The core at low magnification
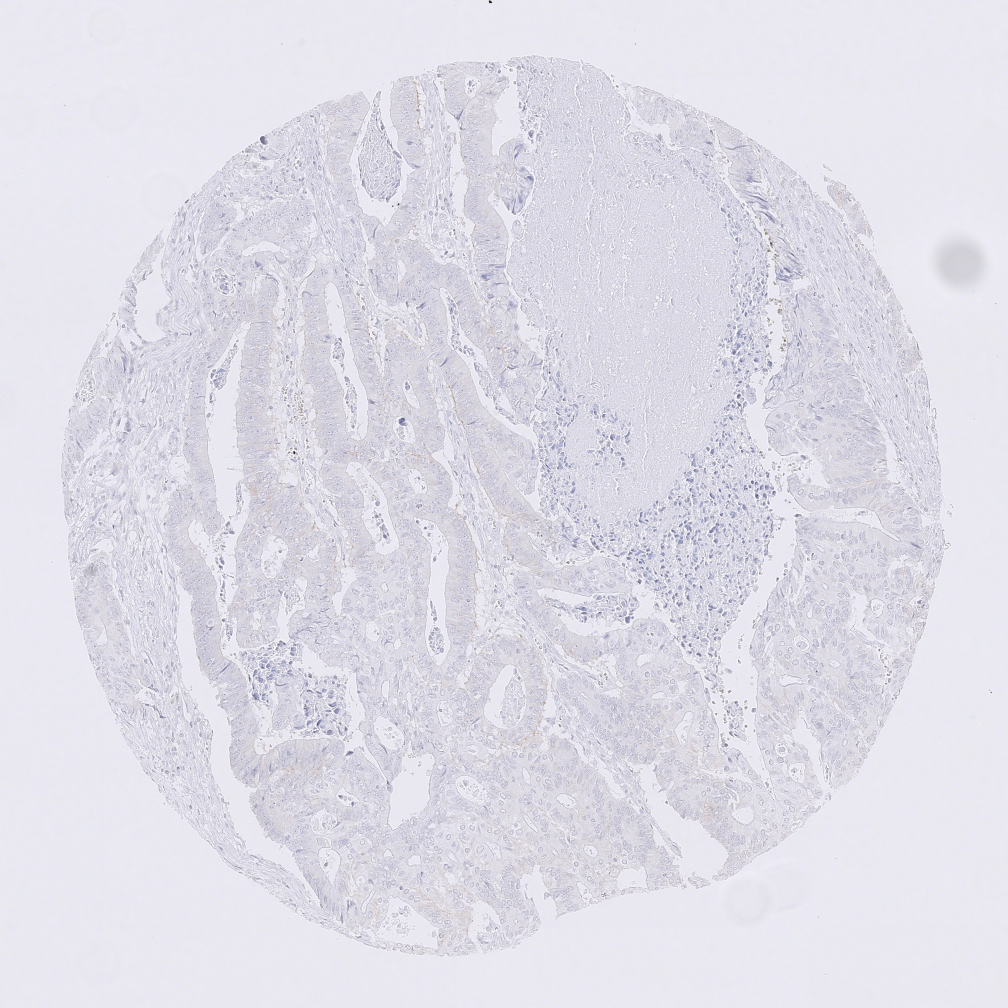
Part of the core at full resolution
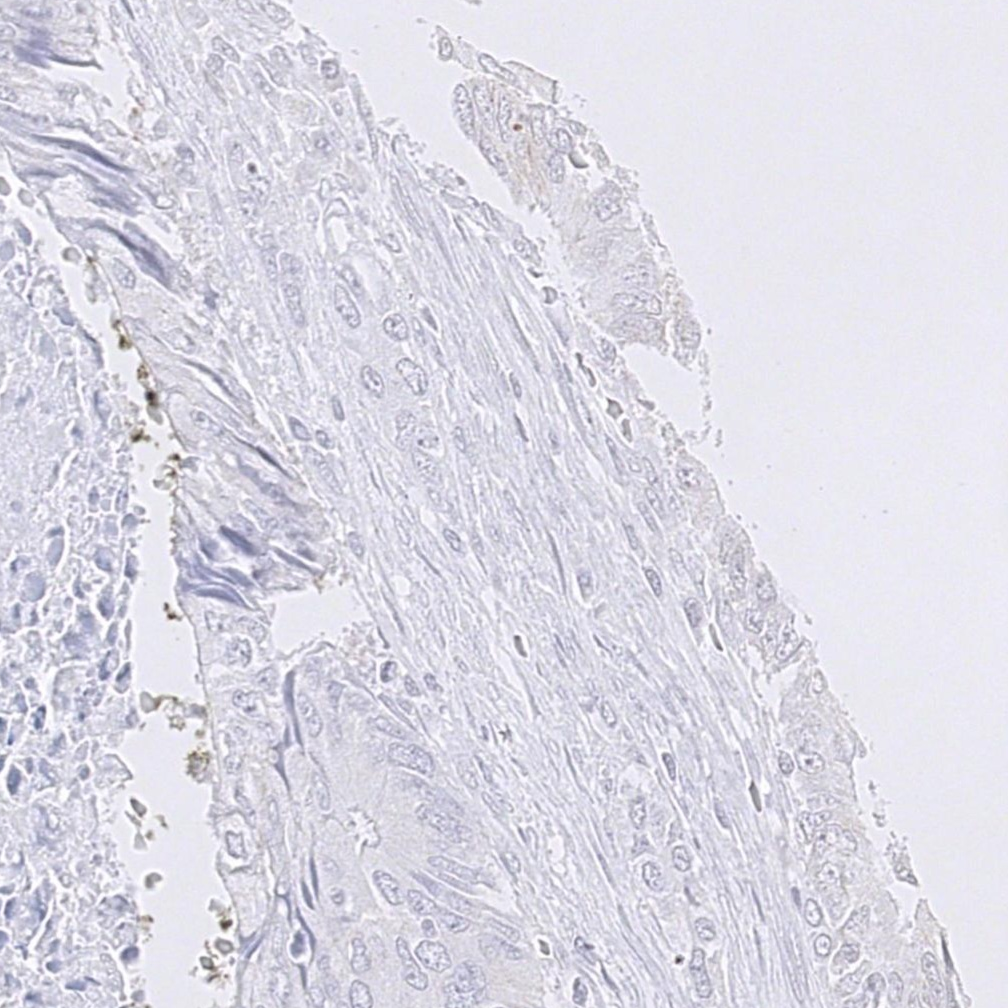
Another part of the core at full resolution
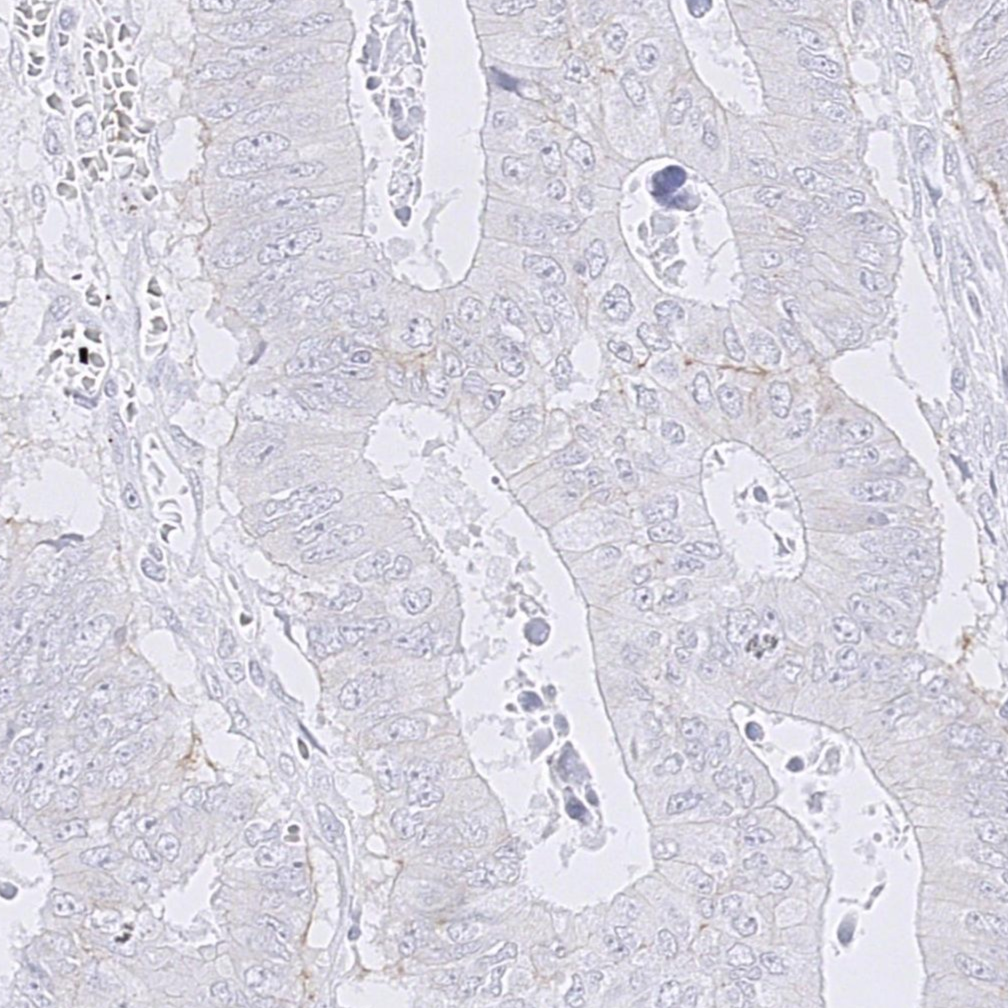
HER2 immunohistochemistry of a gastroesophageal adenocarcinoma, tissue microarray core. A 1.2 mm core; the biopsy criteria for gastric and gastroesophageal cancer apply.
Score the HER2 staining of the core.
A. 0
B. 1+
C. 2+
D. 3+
A. 0